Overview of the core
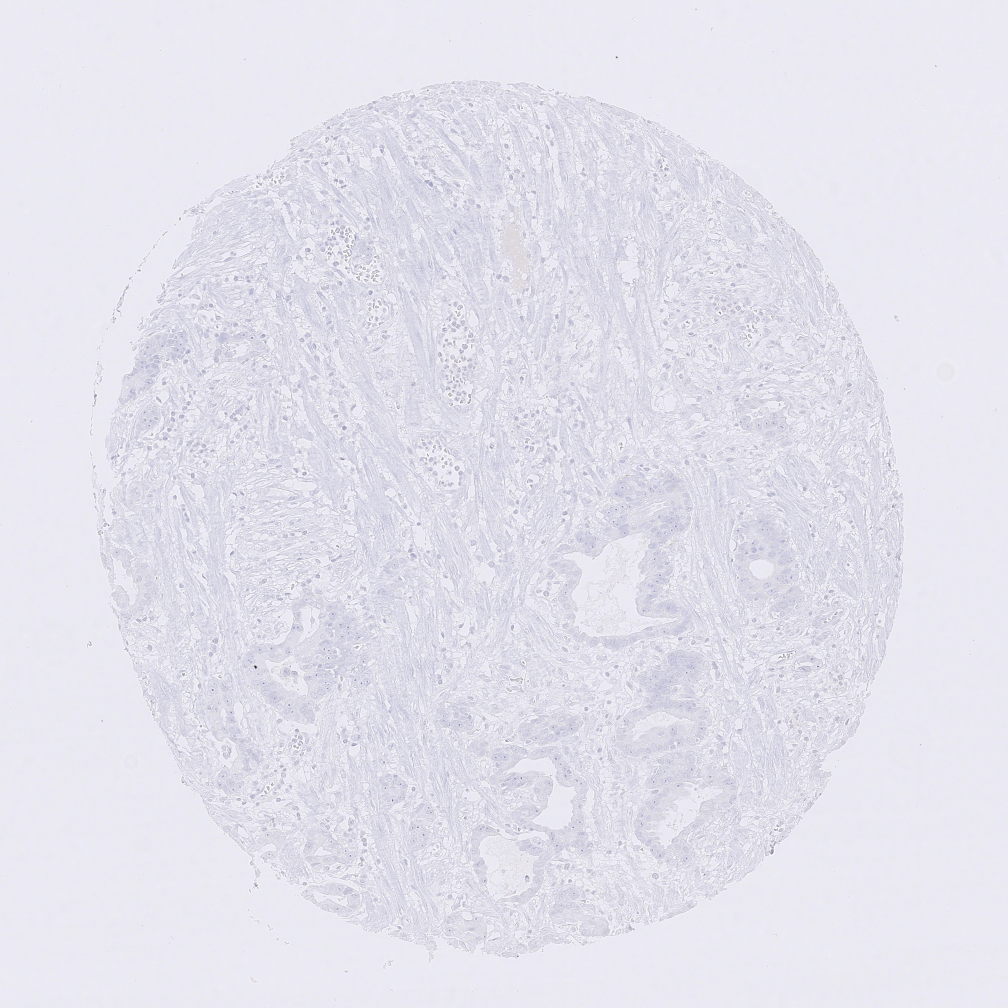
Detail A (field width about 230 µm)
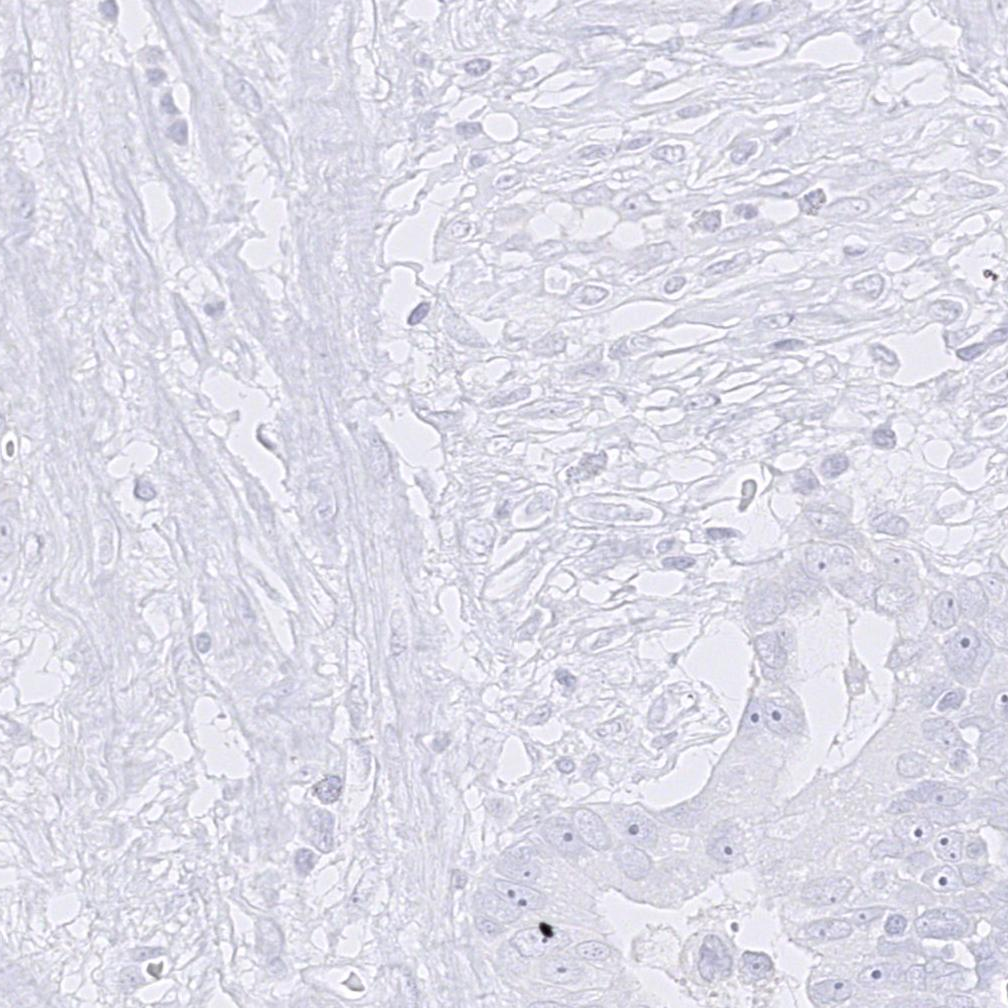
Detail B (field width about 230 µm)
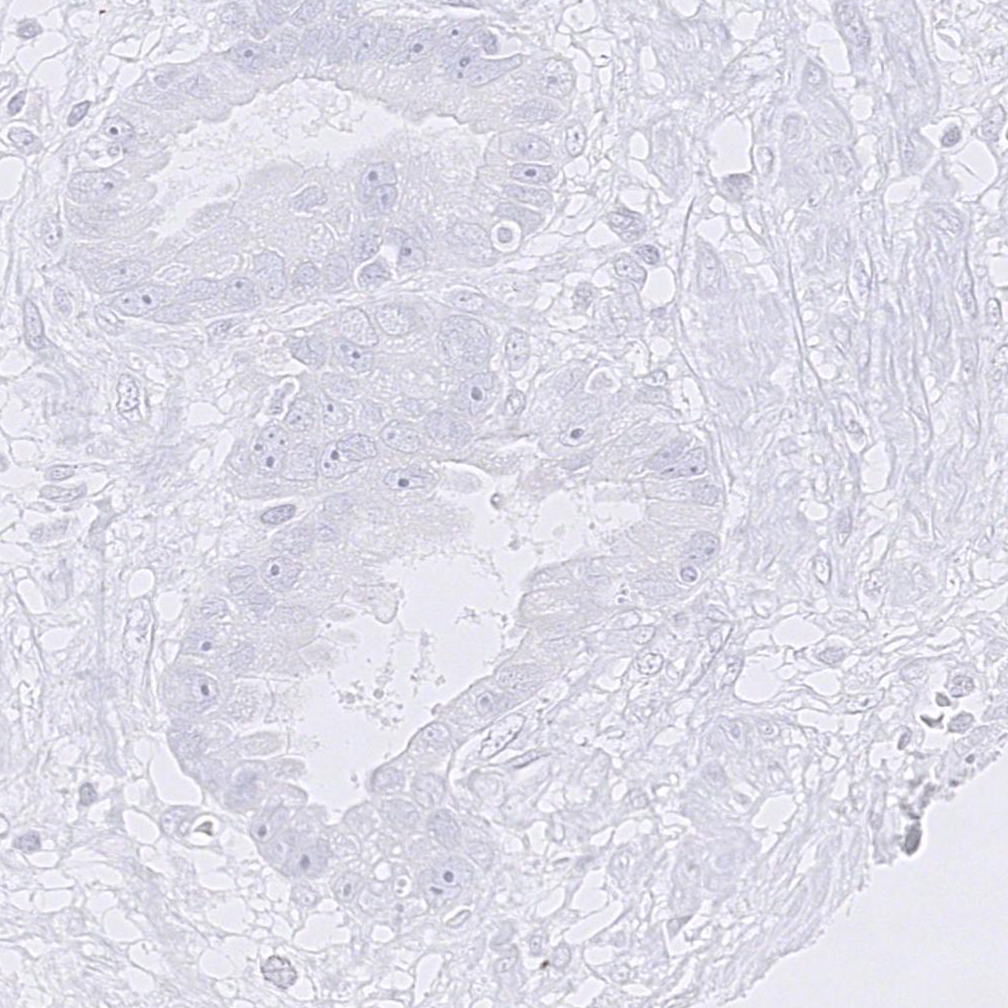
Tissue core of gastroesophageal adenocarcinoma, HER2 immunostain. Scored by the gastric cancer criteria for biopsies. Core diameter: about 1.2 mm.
HER2 score: 0
Interpretation: negative